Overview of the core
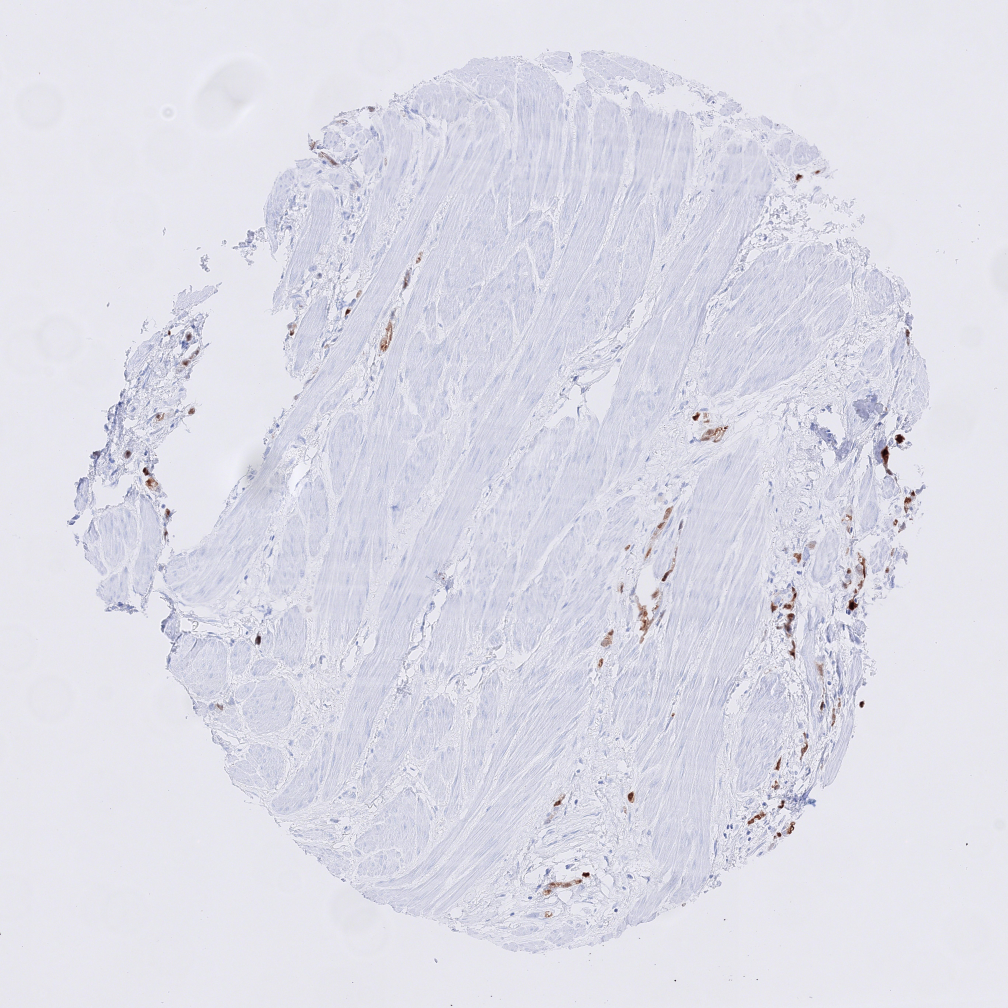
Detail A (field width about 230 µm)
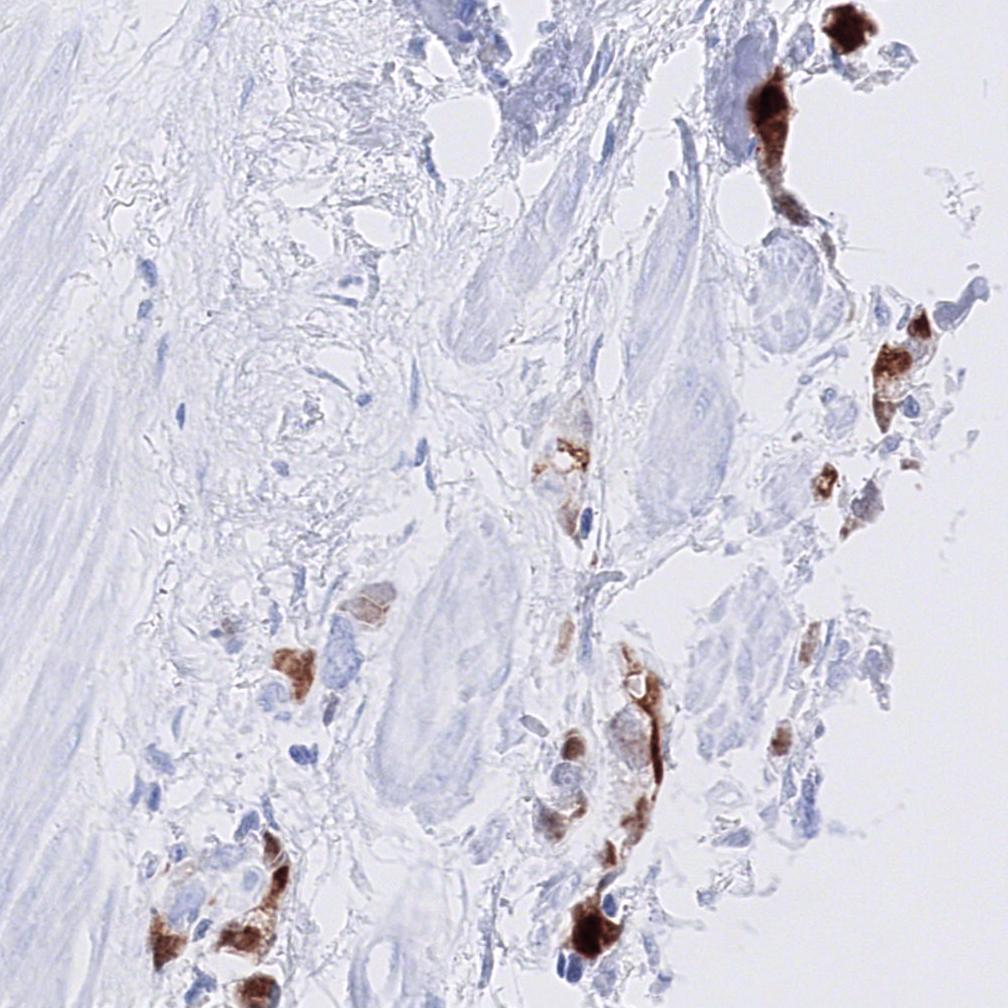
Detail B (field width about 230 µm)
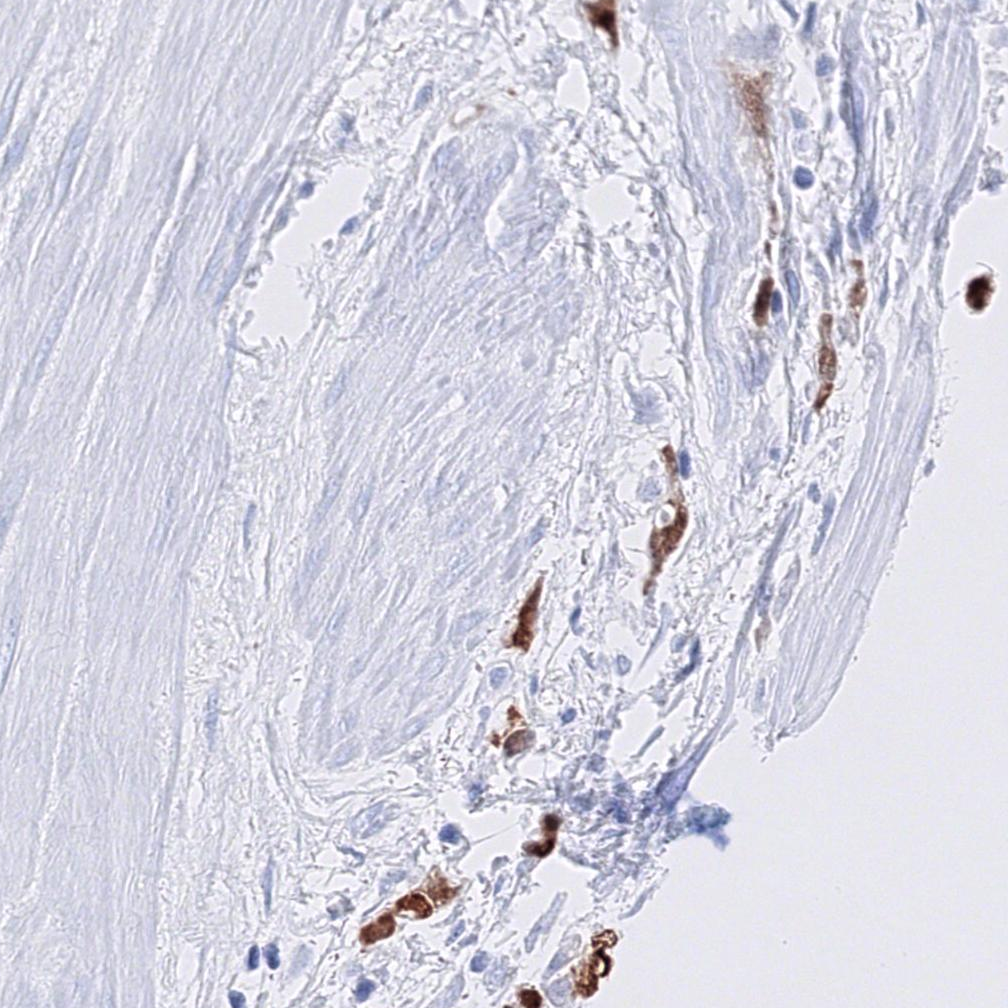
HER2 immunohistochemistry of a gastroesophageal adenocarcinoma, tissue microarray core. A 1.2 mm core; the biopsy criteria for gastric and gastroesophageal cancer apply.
Score 1+, which is negative.